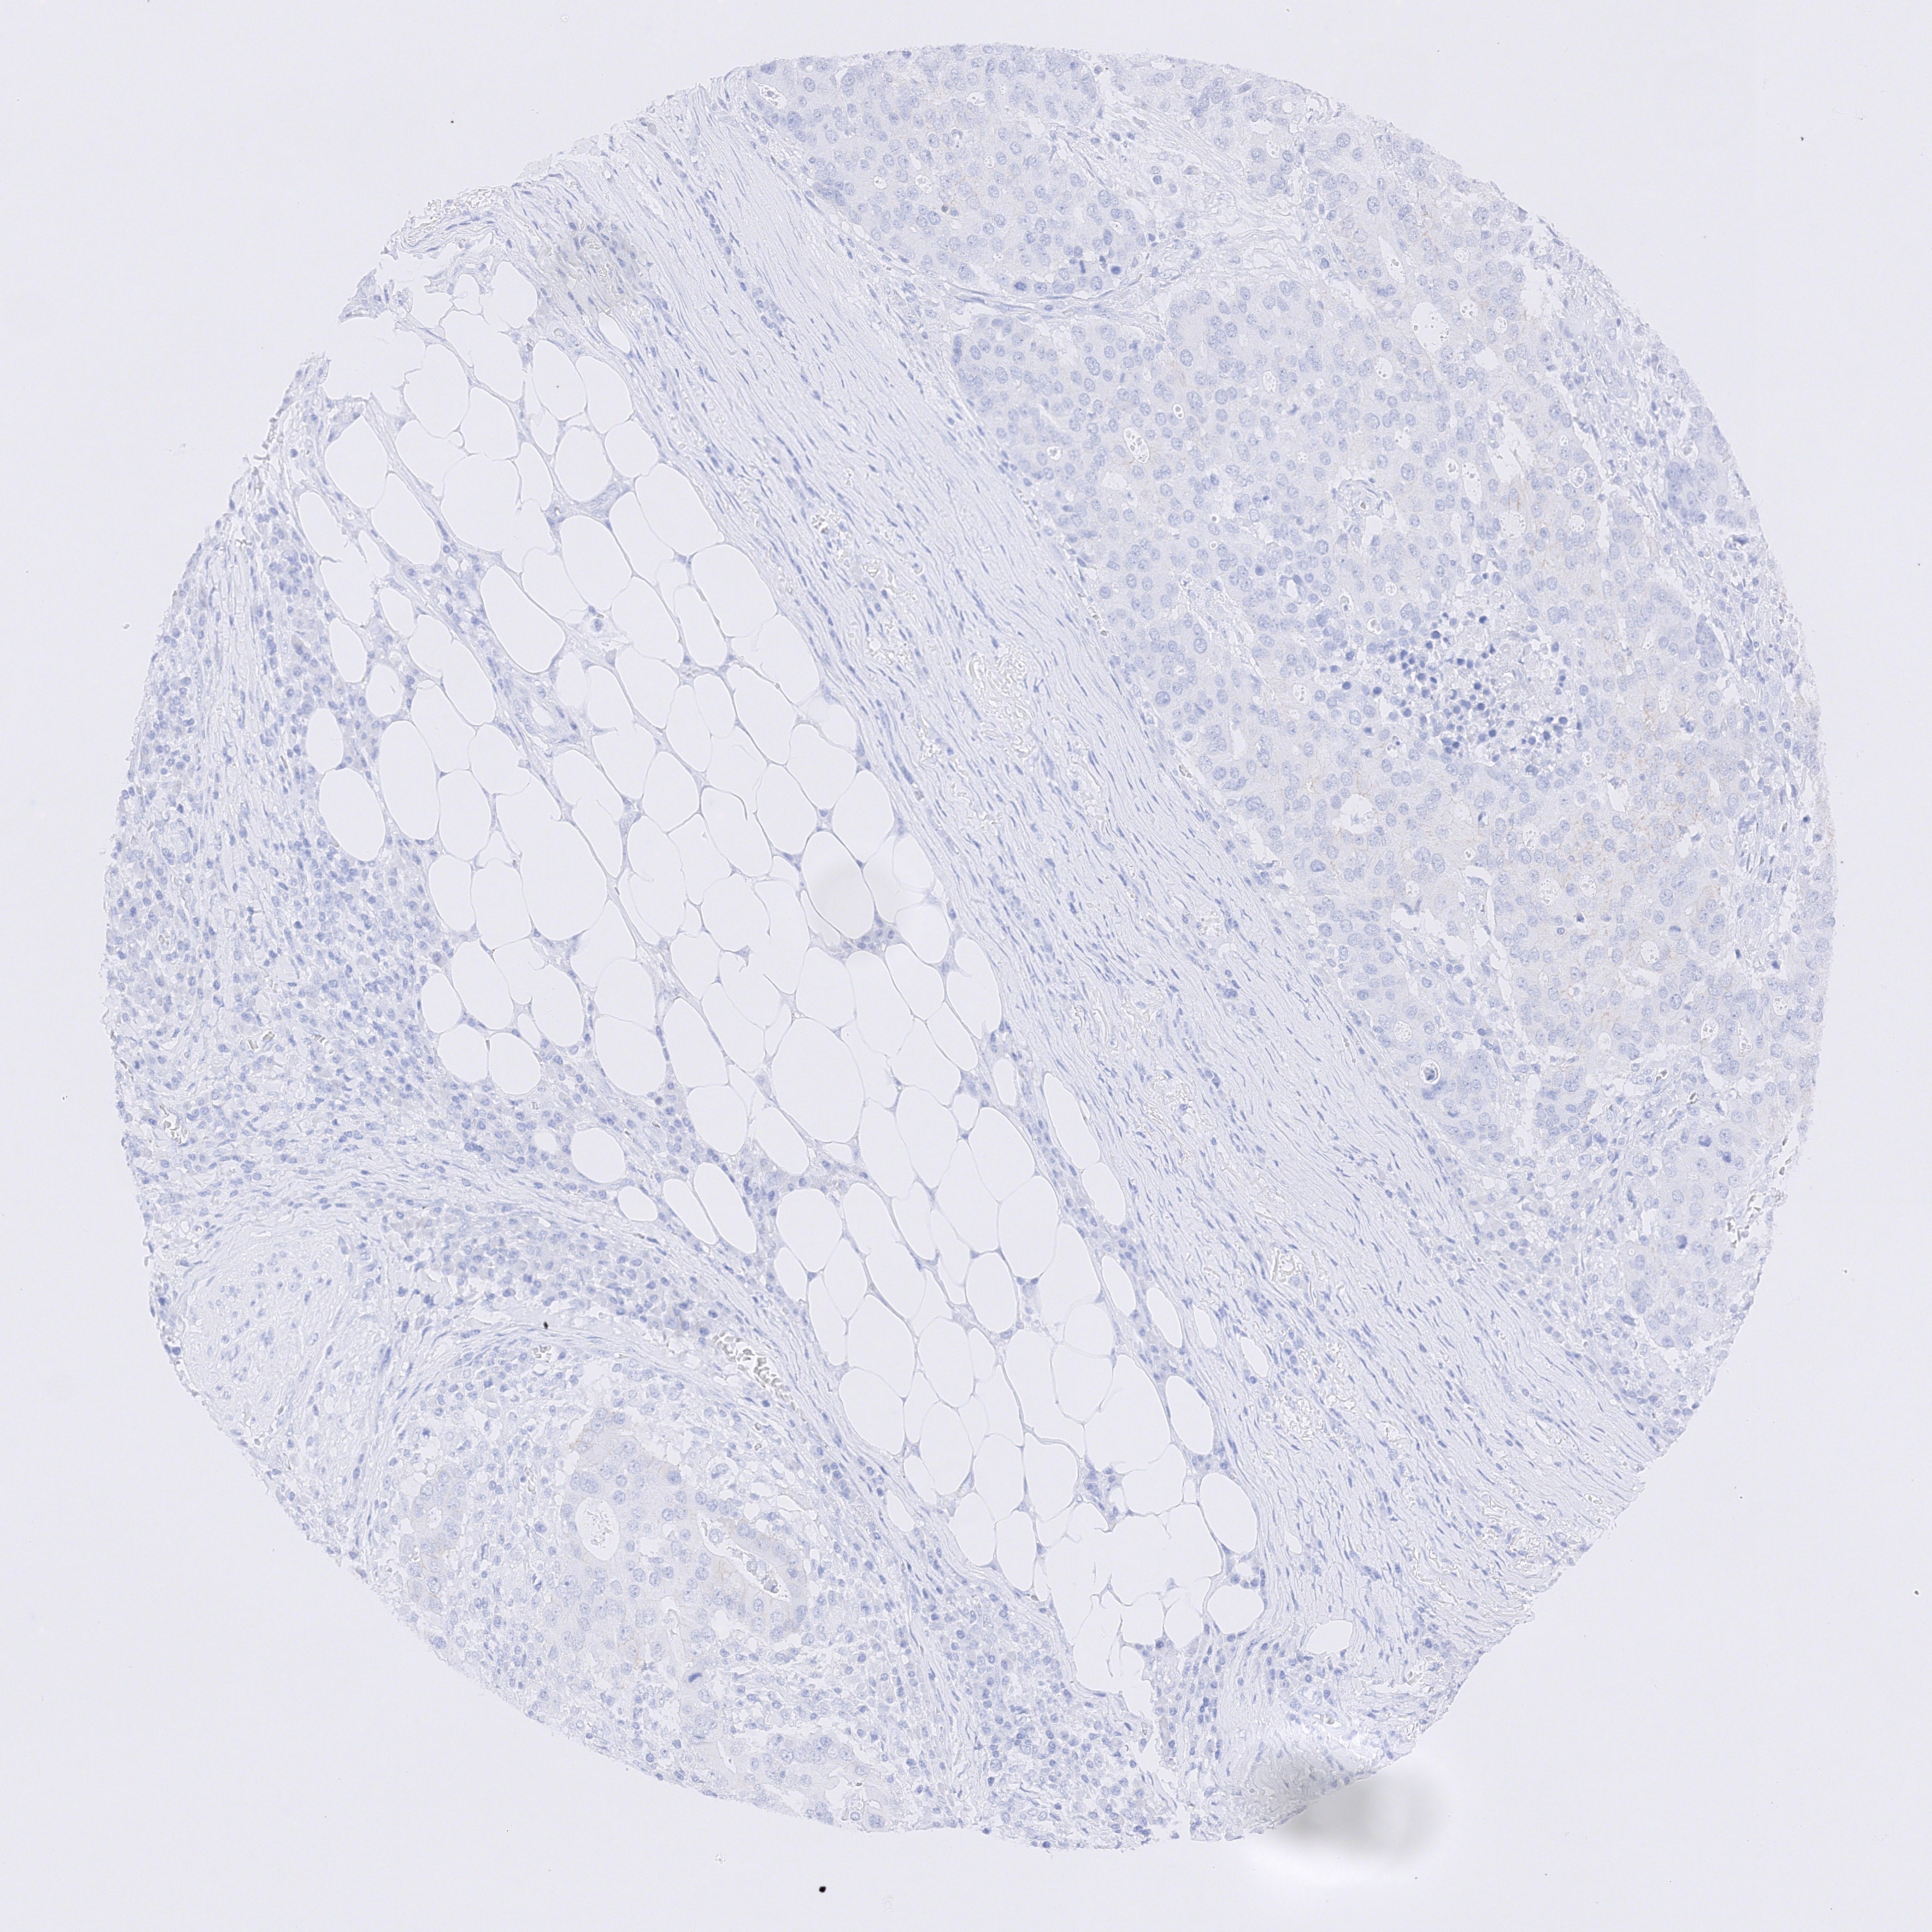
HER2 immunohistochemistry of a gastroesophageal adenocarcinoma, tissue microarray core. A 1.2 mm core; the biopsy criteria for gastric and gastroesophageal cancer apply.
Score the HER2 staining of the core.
Score 0, which is negative.